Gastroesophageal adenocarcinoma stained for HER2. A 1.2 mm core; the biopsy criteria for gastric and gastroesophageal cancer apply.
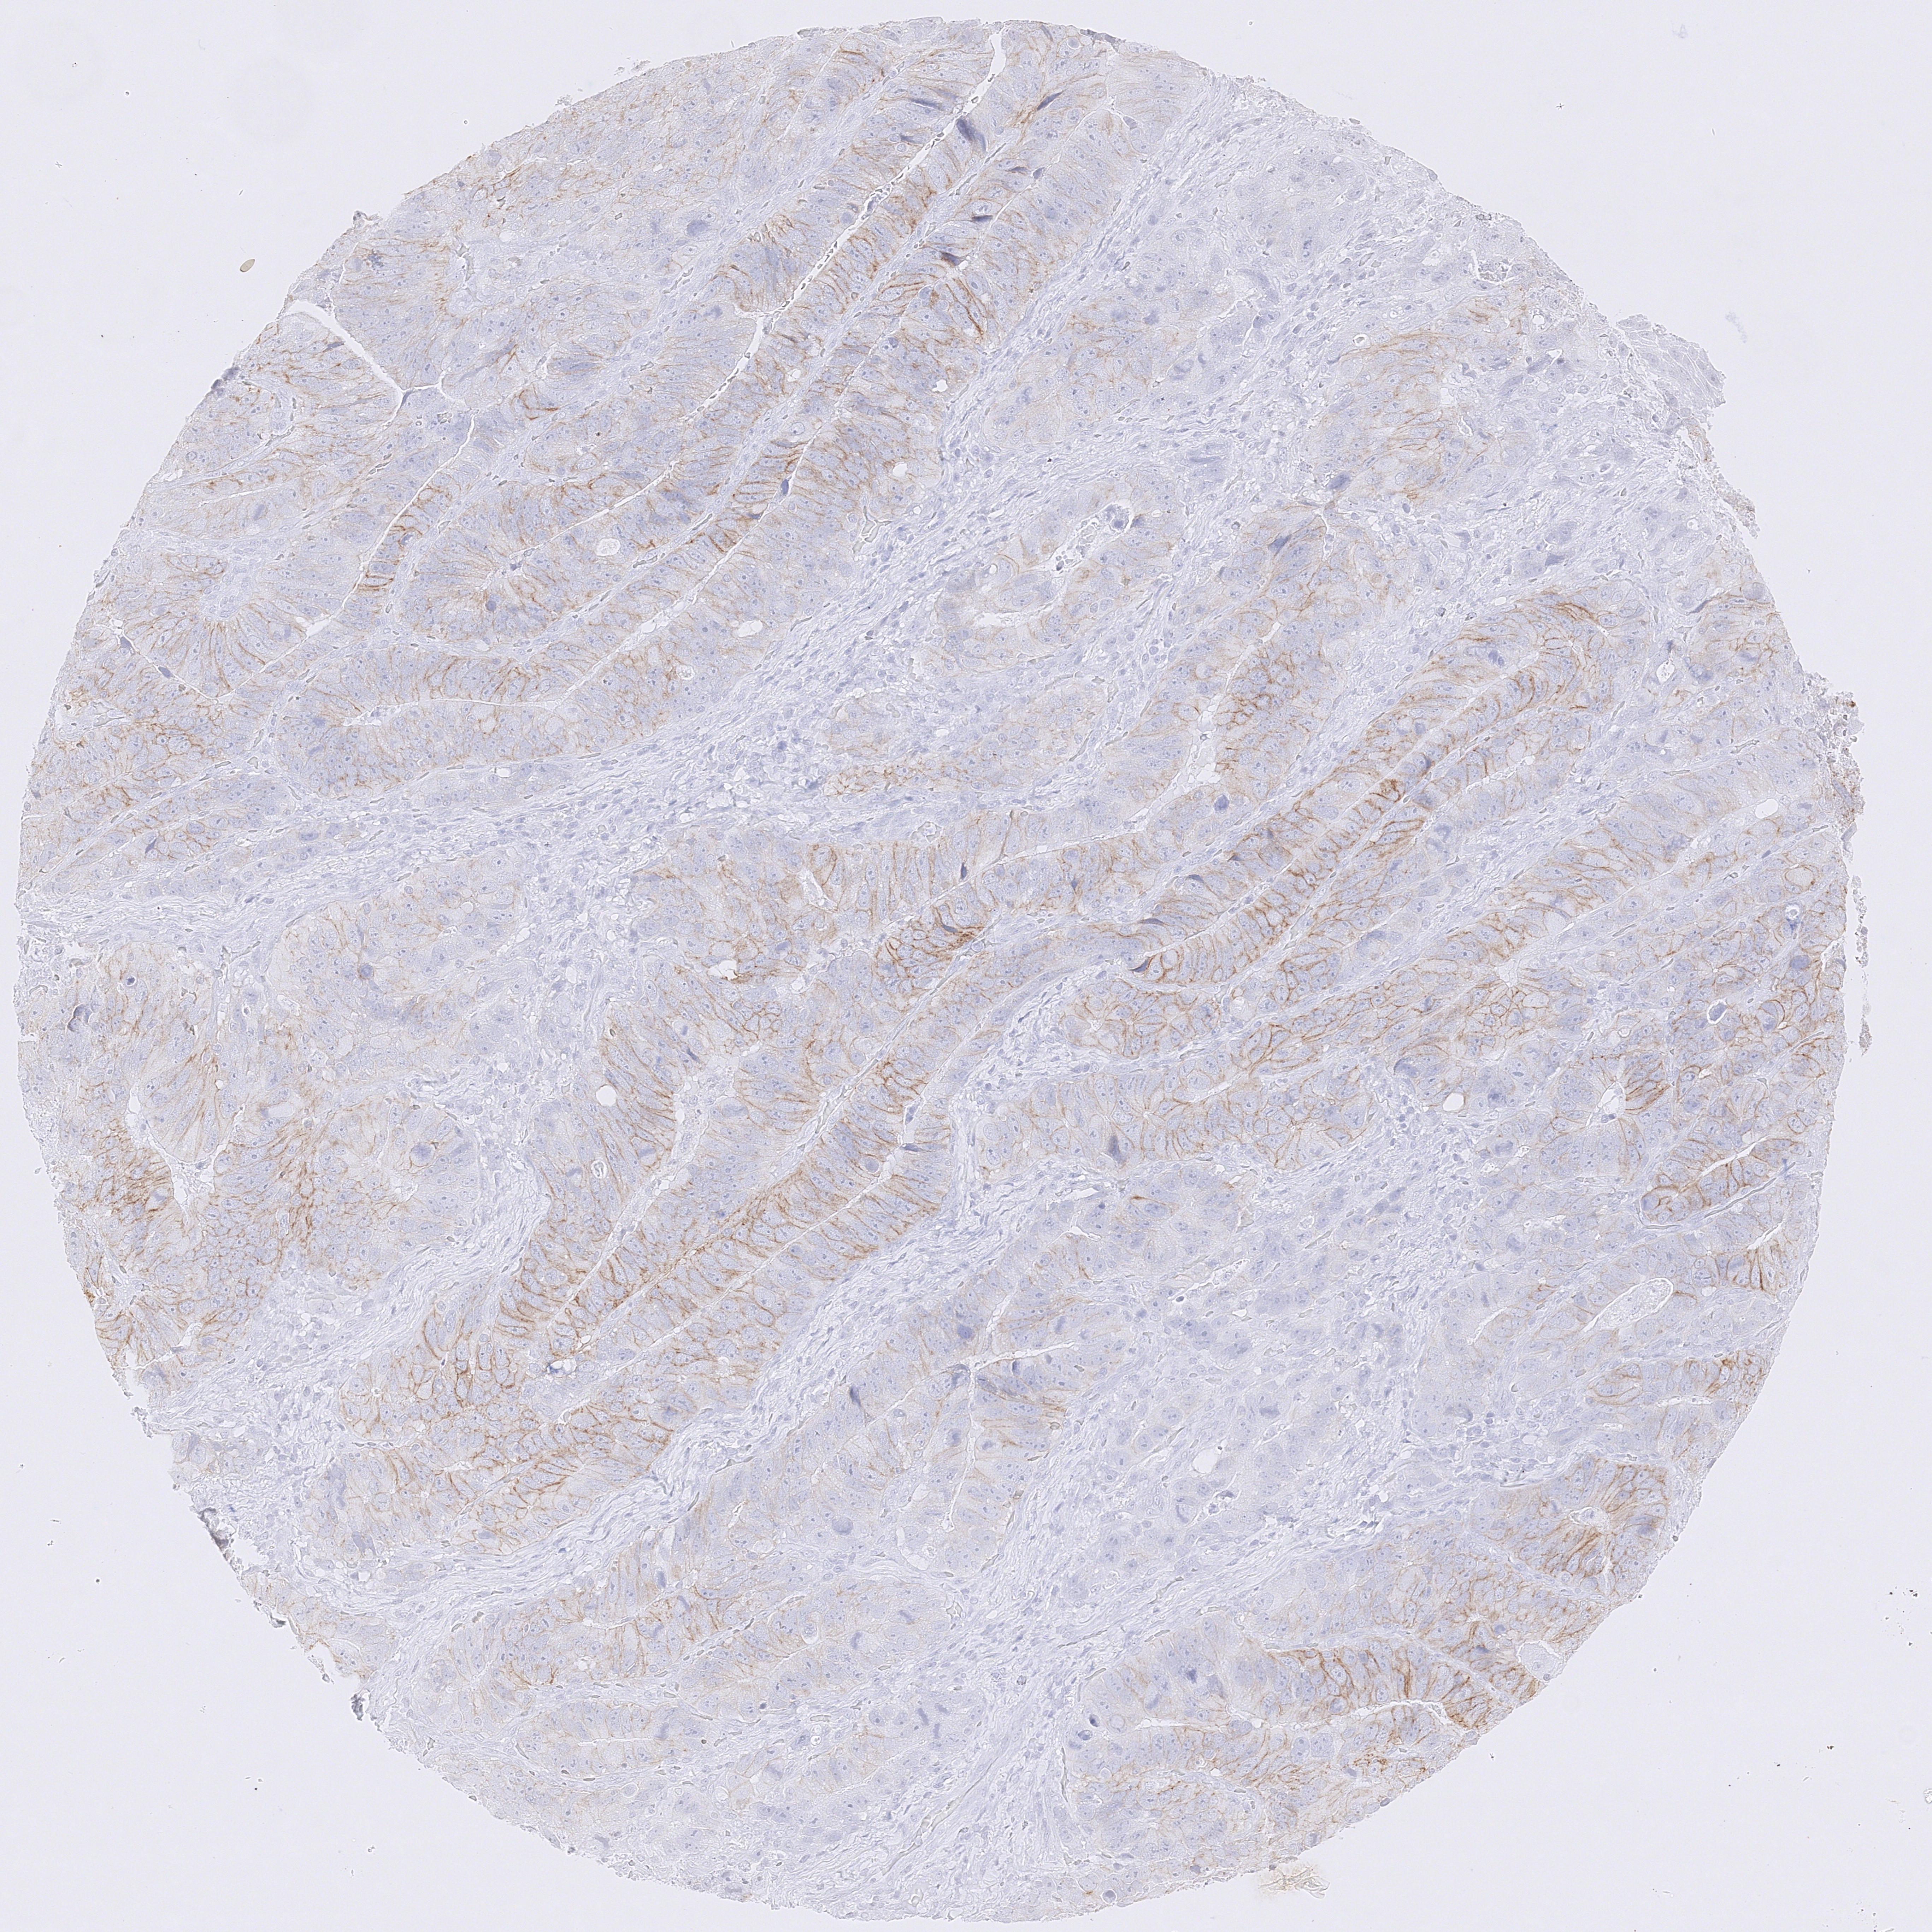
IHC score: 2+
Interpretation: equivocal
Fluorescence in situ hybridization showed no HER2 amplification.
The final HER2 status is negative.